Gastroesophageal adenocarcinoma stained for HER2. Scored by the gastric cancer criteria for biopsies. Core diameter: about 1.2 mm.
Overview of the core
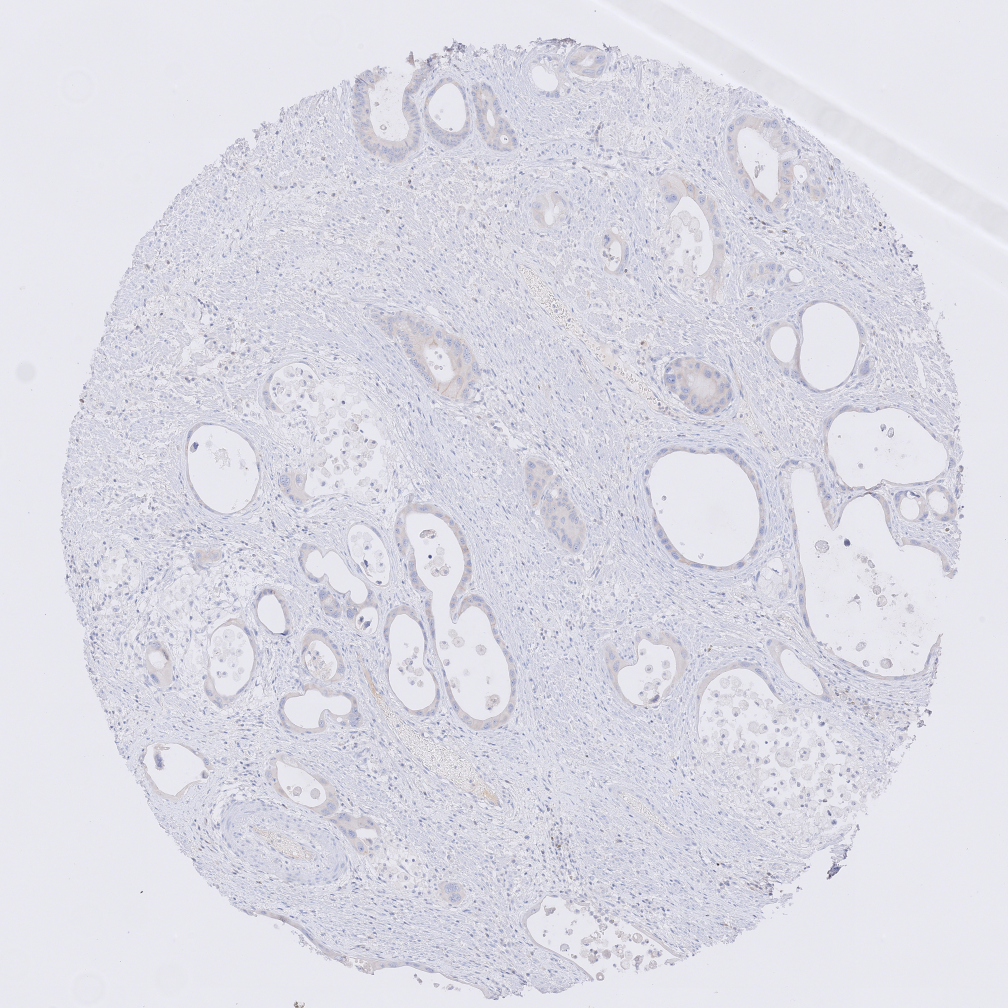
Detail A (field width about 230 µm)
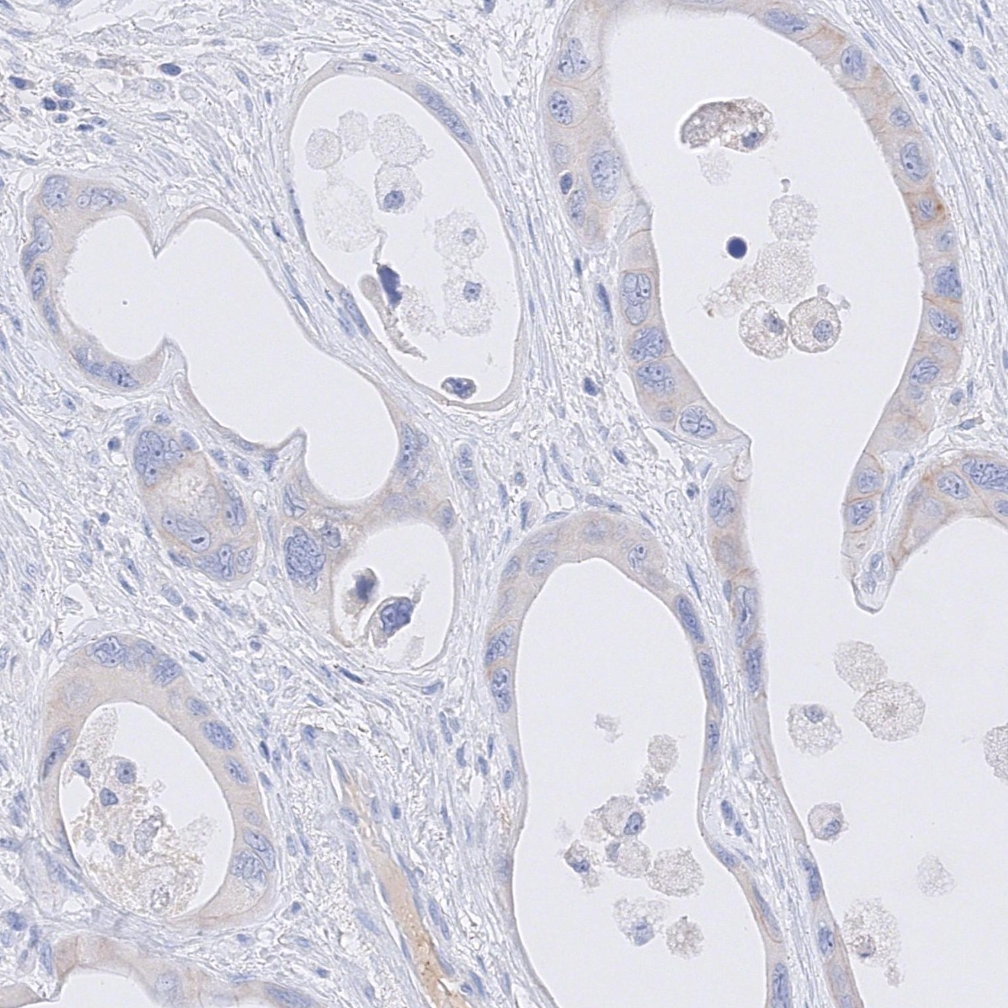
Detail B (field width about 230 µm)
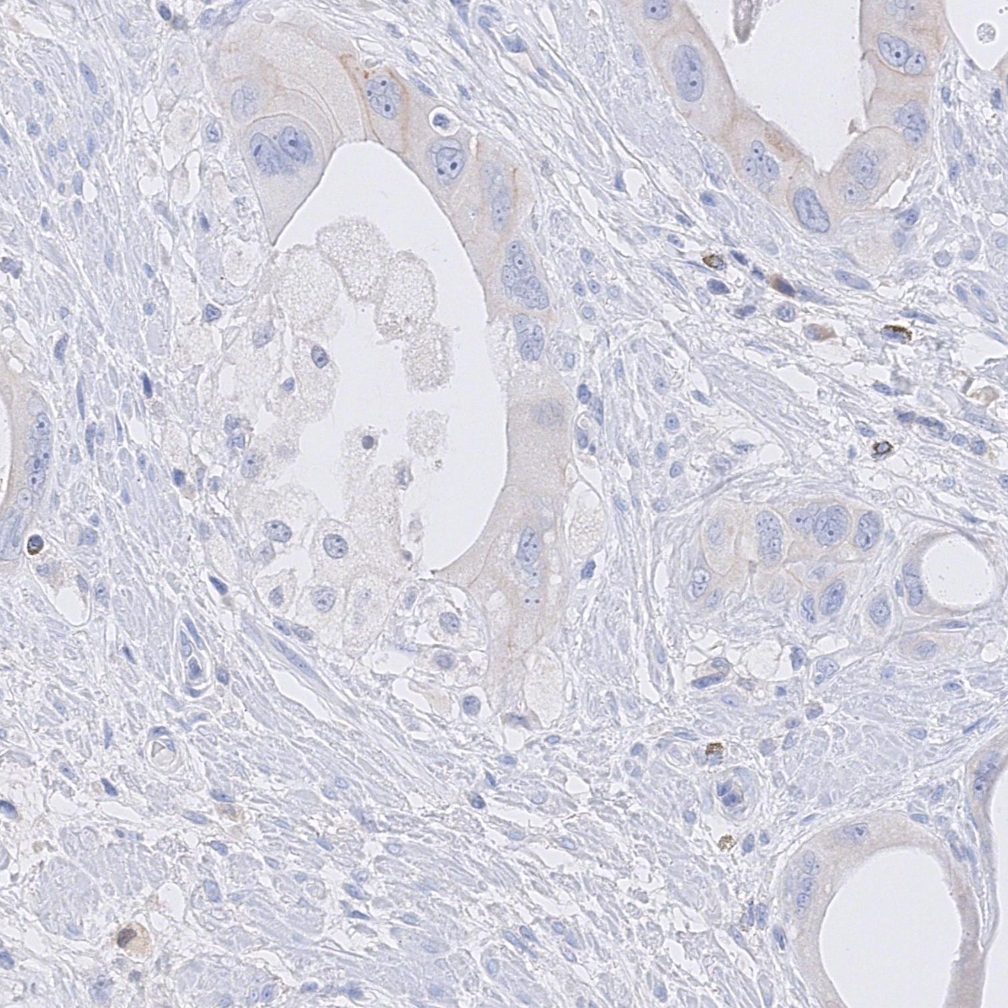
HER2 status: negative